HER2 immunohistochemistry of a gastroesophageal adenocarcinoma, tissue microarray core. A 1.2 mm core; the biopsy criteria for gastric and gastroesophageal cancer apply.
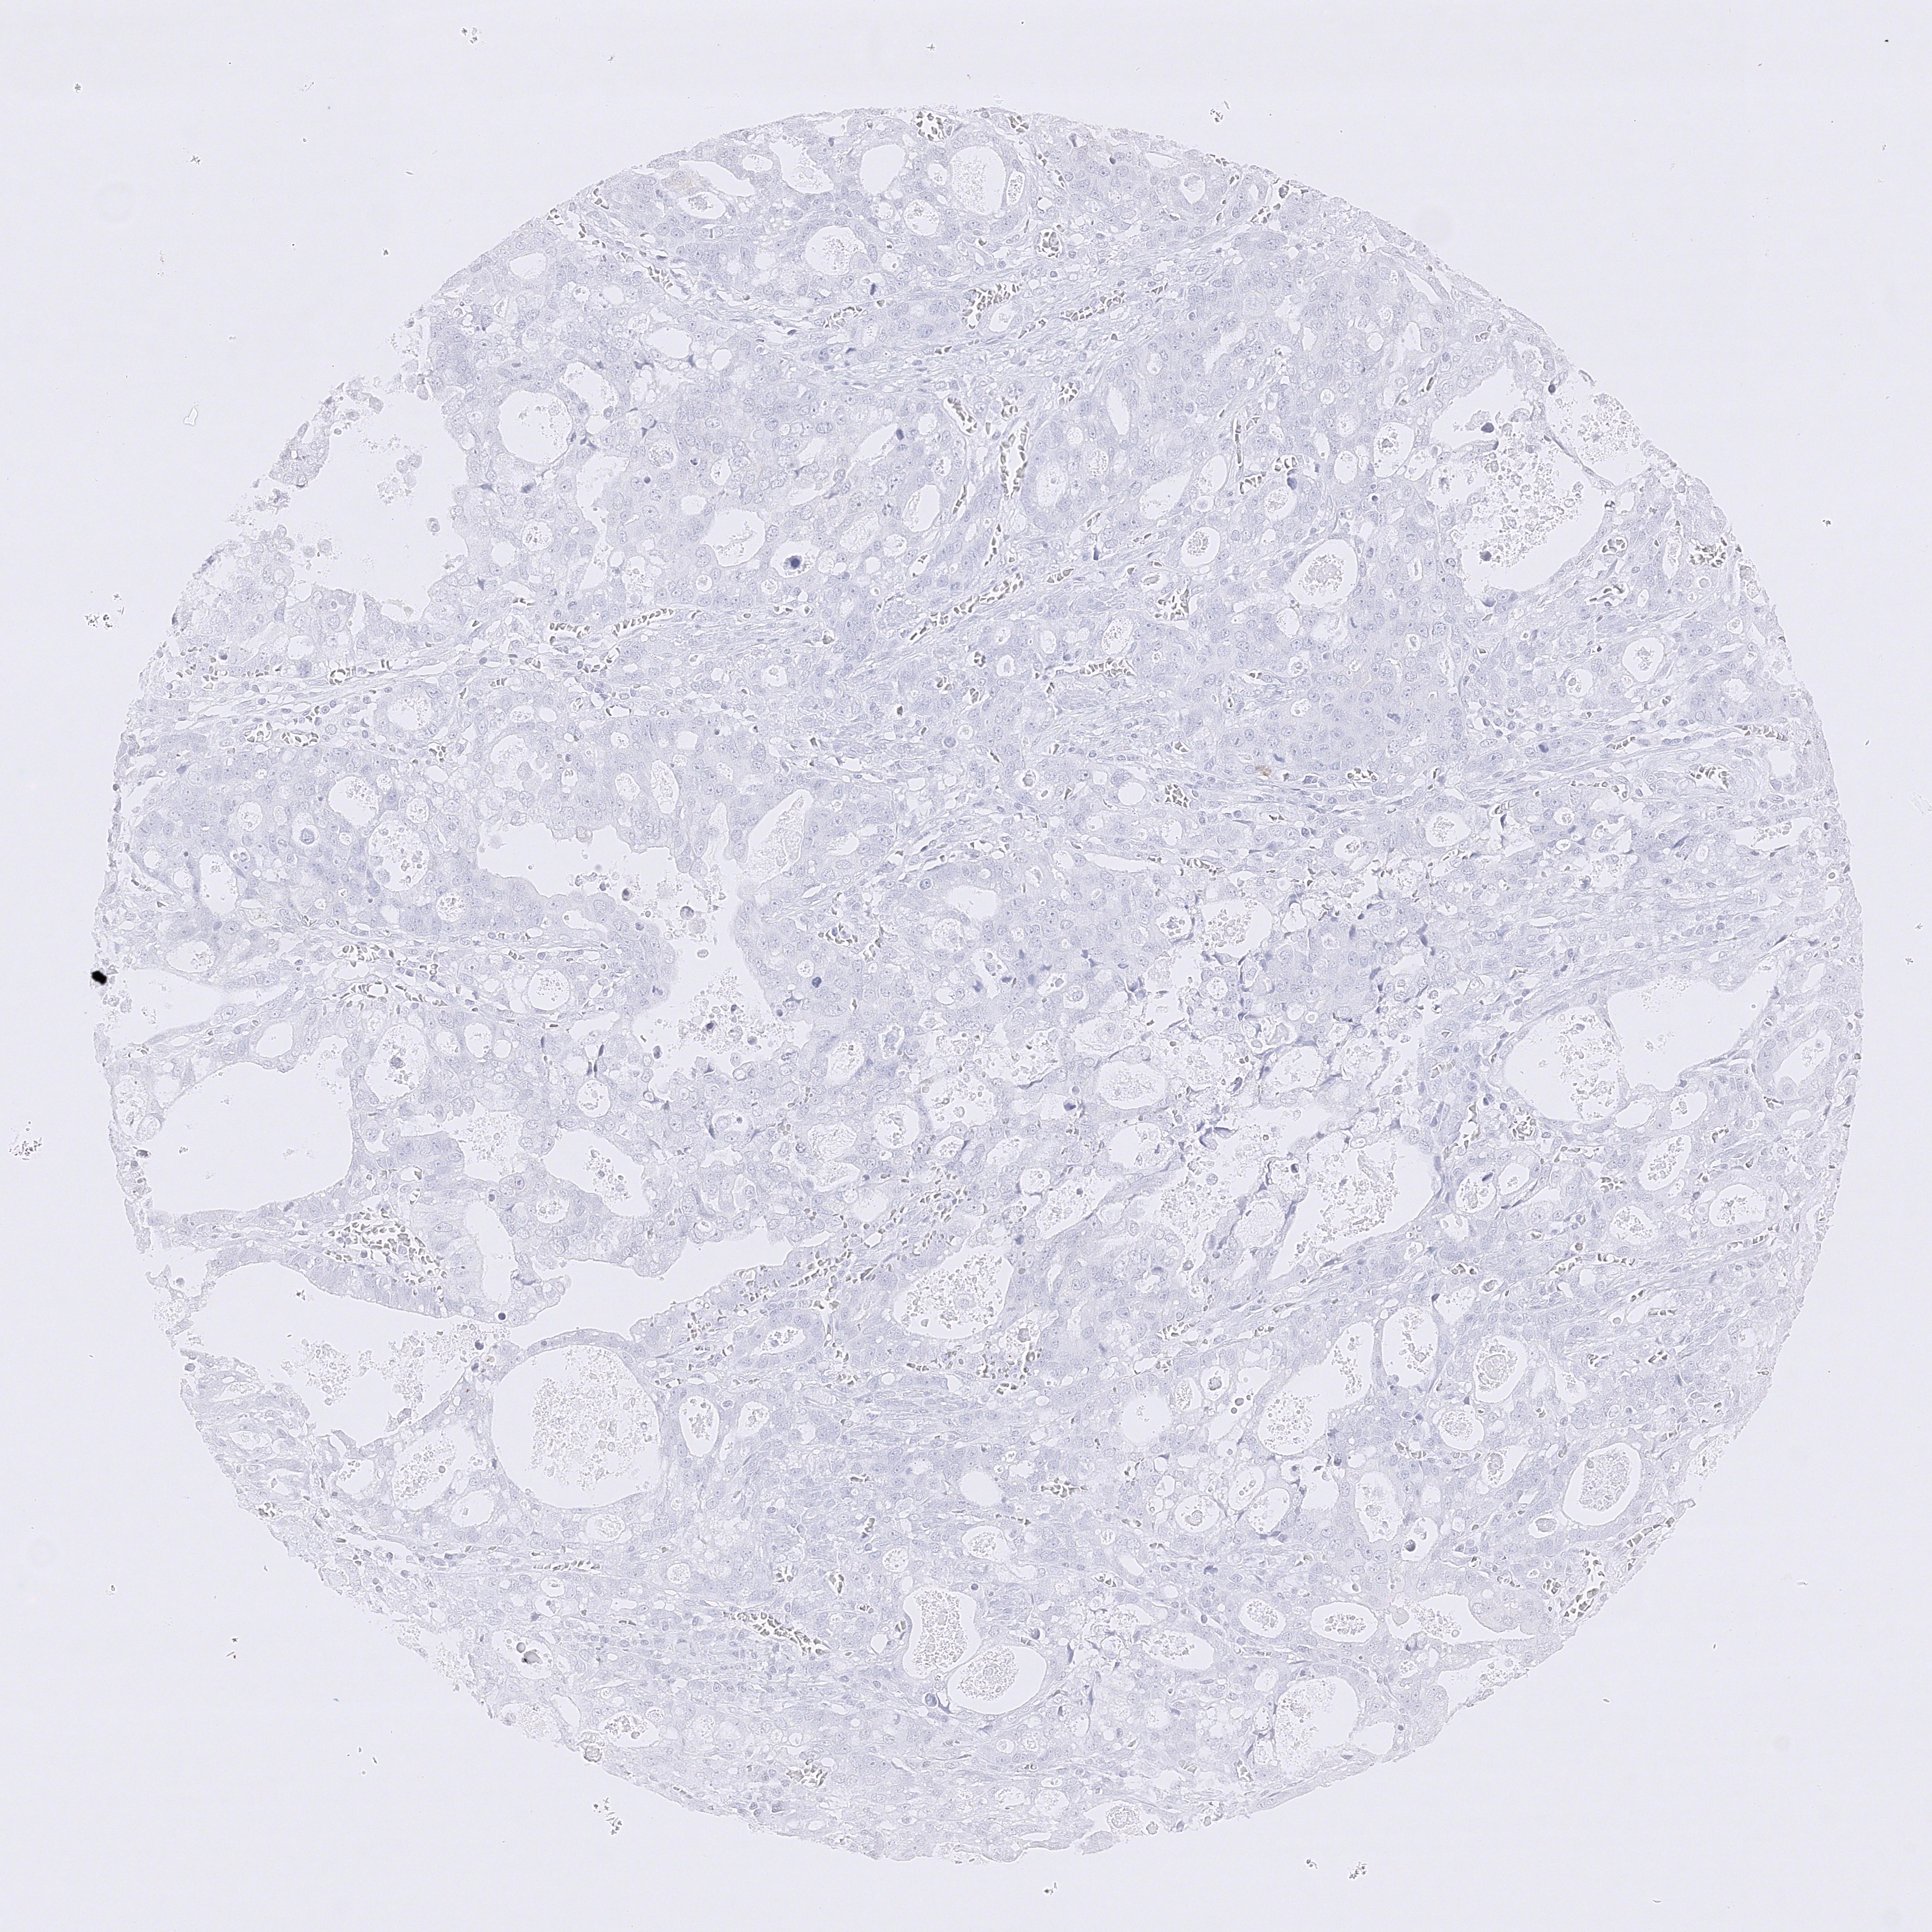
Score 0, which is negative.